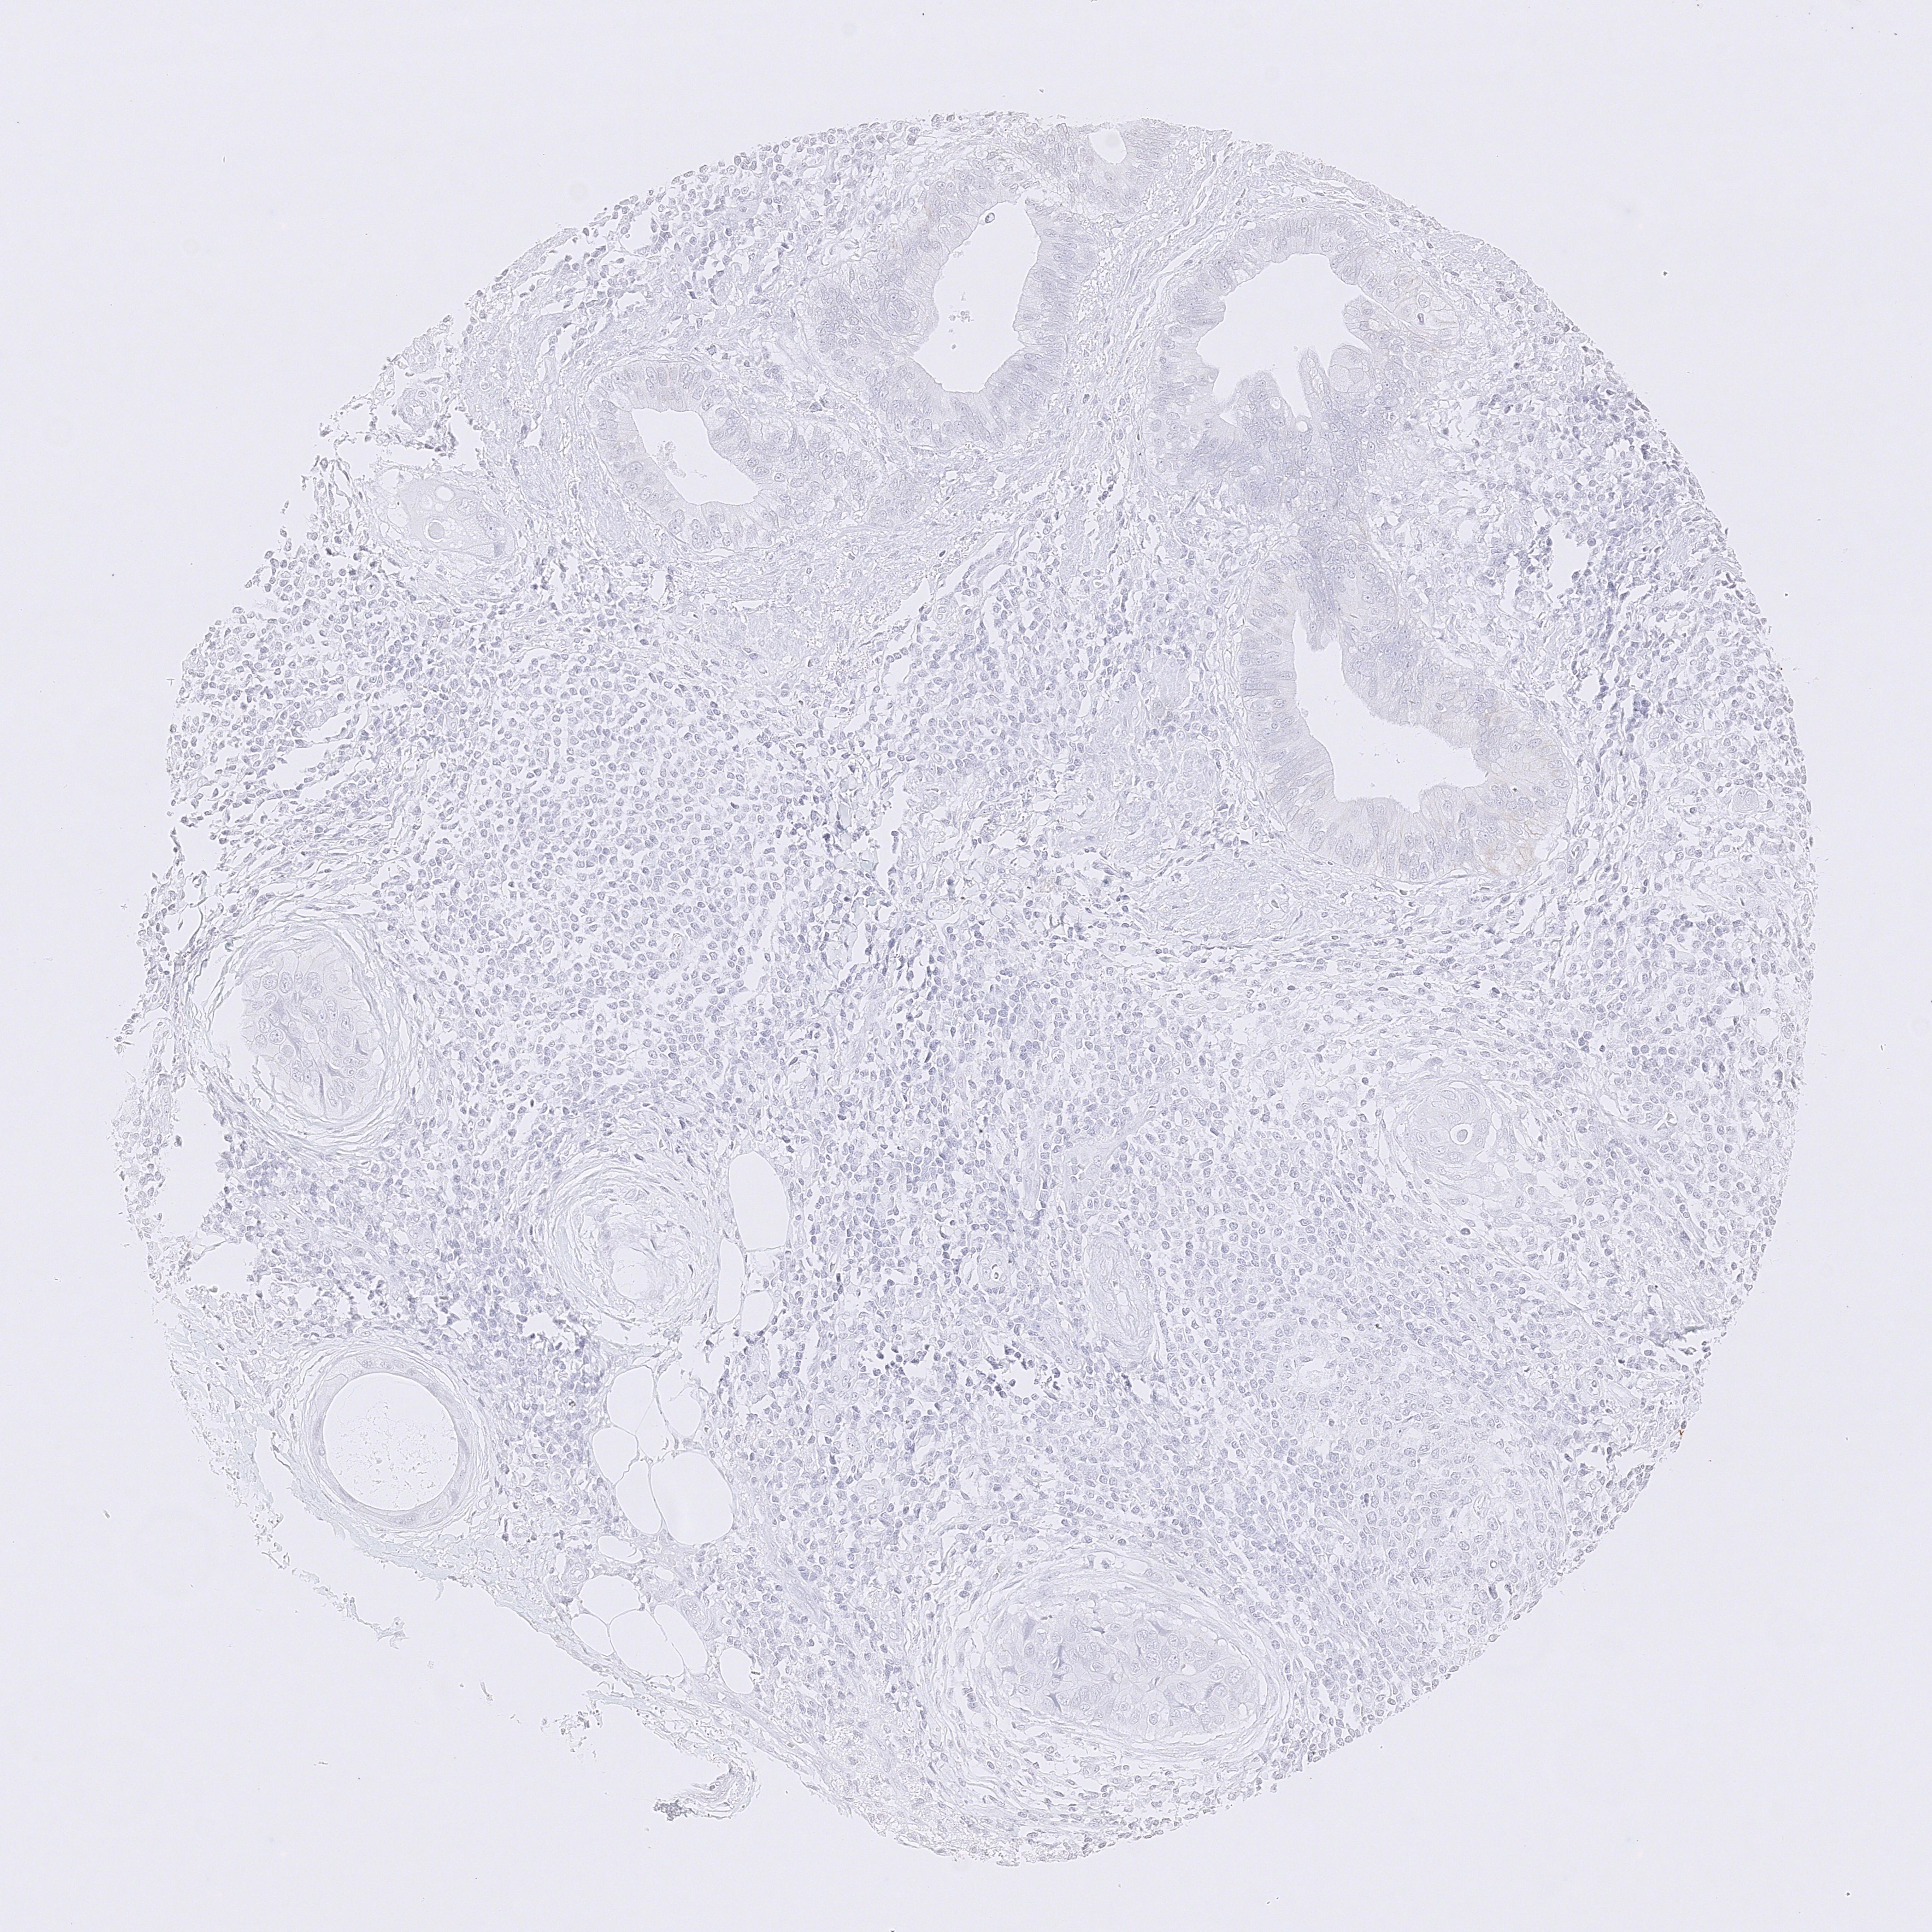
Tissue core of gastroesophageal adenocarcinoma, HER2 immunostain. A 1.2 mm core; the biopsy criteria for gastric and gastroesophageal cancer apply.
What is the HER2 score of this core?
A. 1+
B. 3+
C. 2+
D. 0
D. 0